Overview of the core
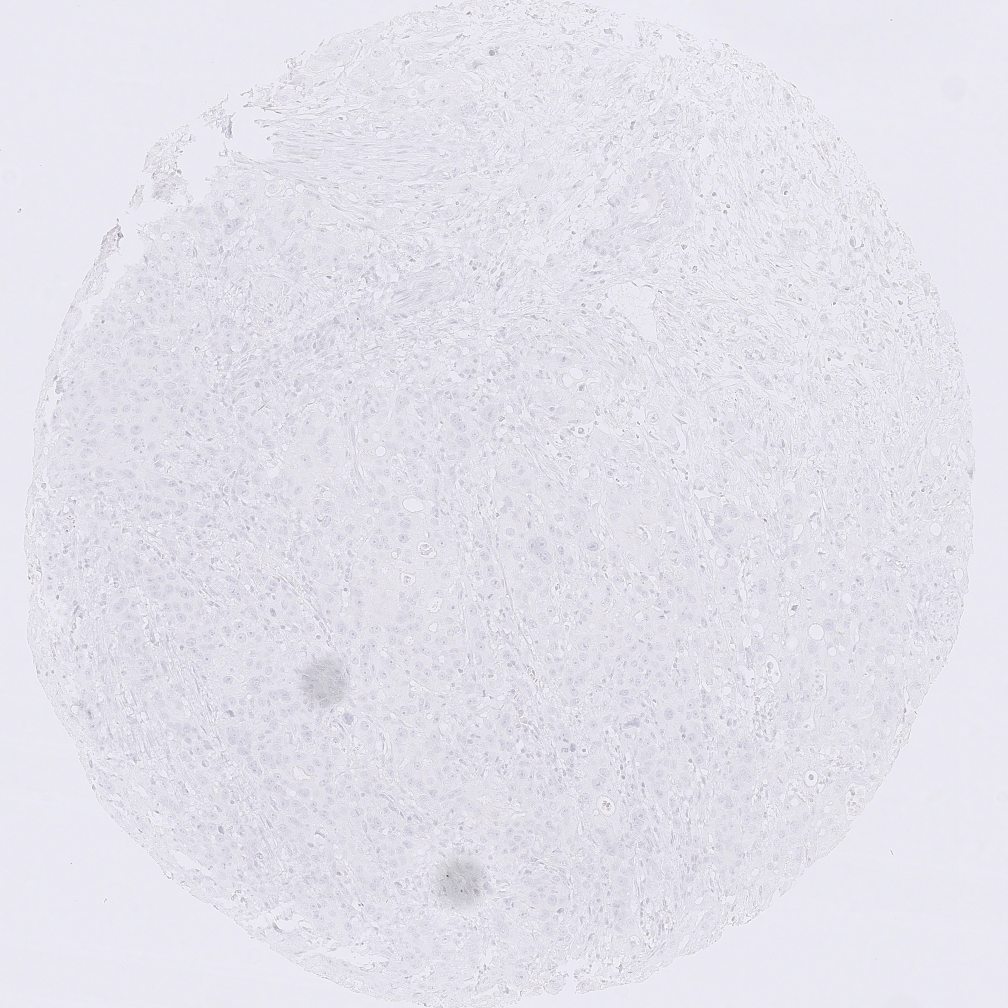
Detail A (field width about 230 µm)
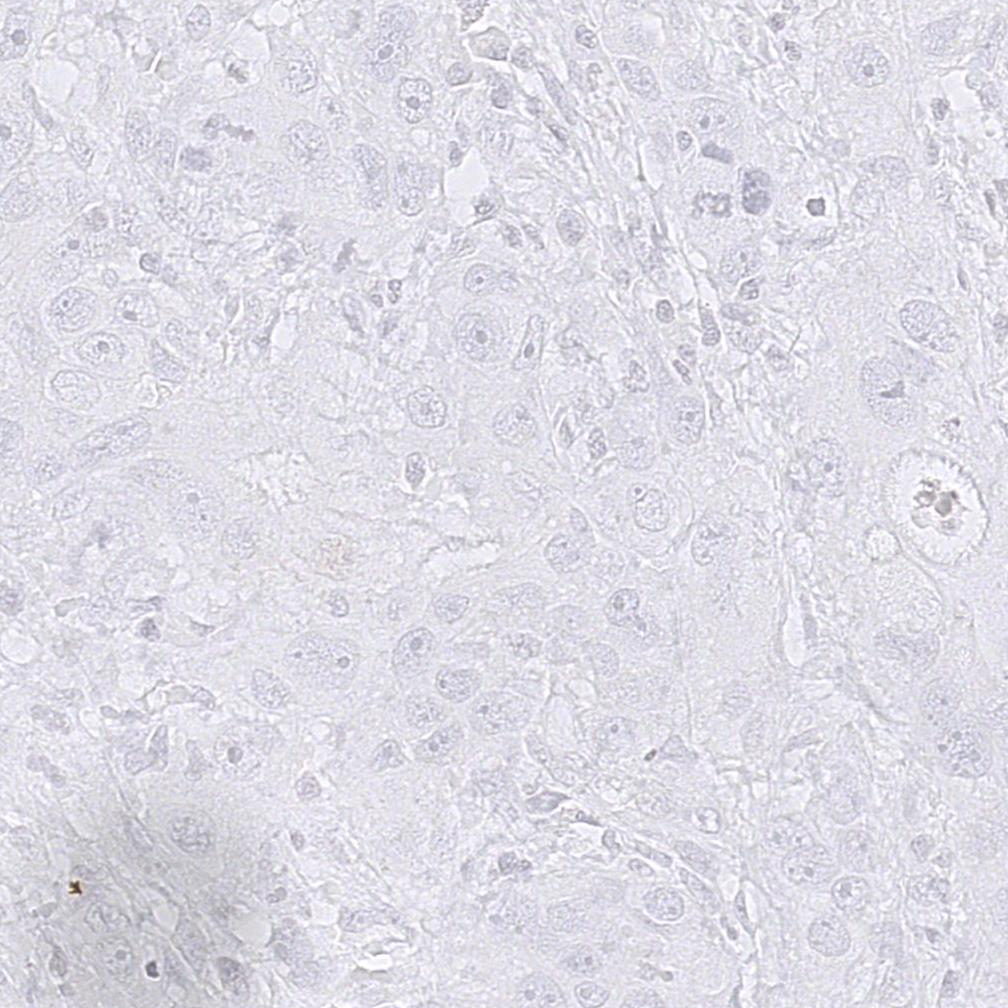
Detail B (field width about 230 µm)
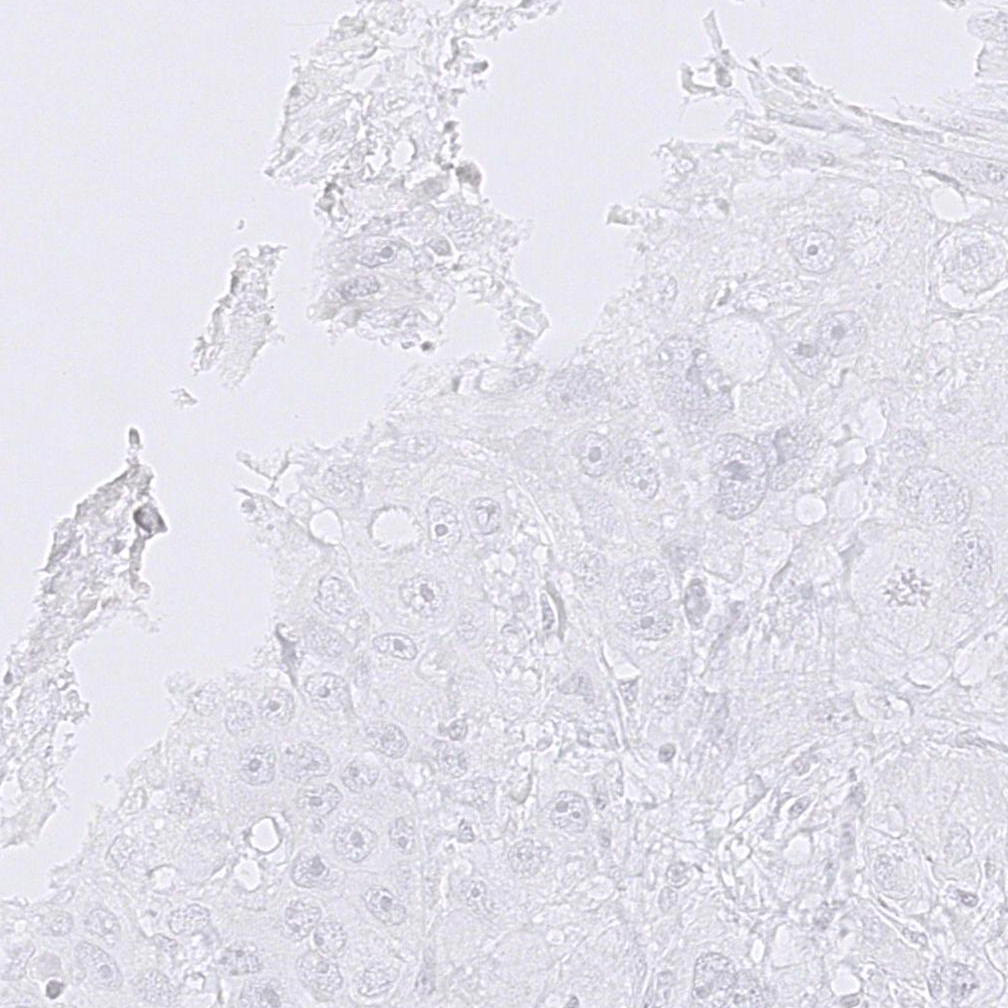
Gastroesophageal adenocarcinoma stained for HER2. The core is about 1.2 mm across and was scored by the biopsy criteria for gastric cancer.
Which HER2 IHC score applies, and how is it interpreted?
IHC score: 0 (negative).